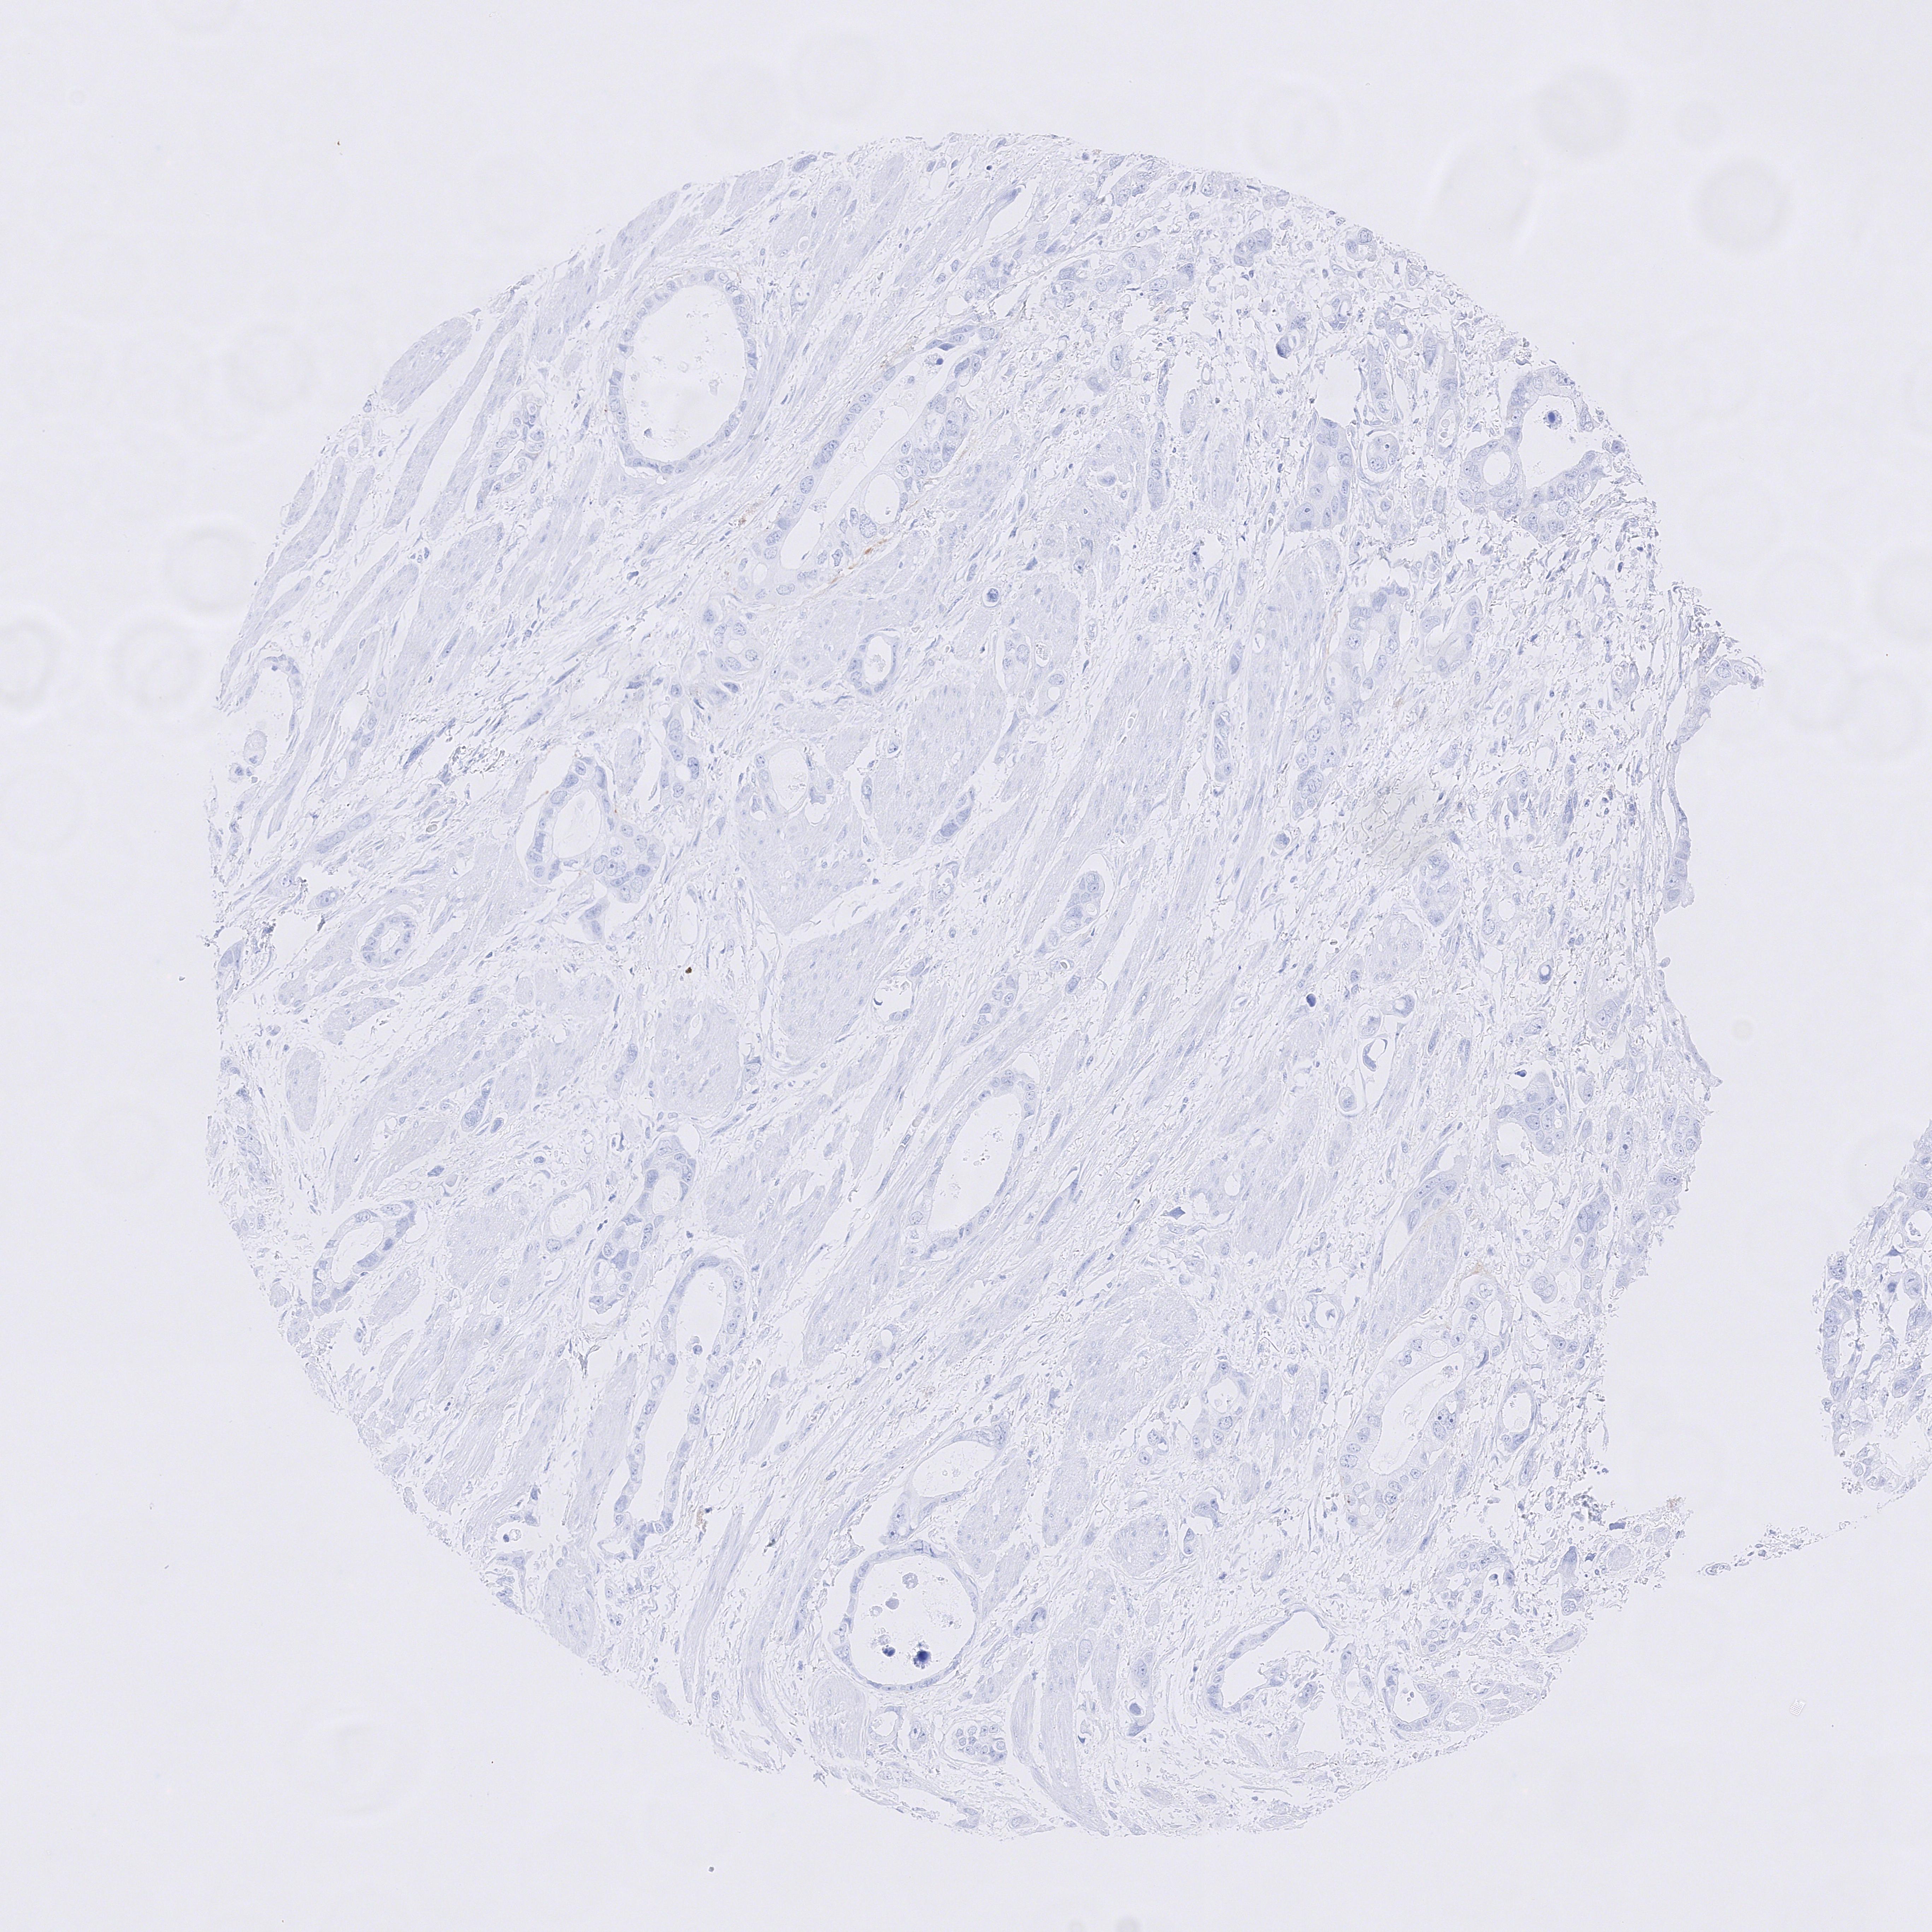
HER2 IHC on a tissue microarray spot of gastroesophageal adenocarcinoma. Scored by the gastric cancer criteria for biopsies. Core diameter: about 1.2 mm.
HER2 IHC score: 0
Interpretation: negative